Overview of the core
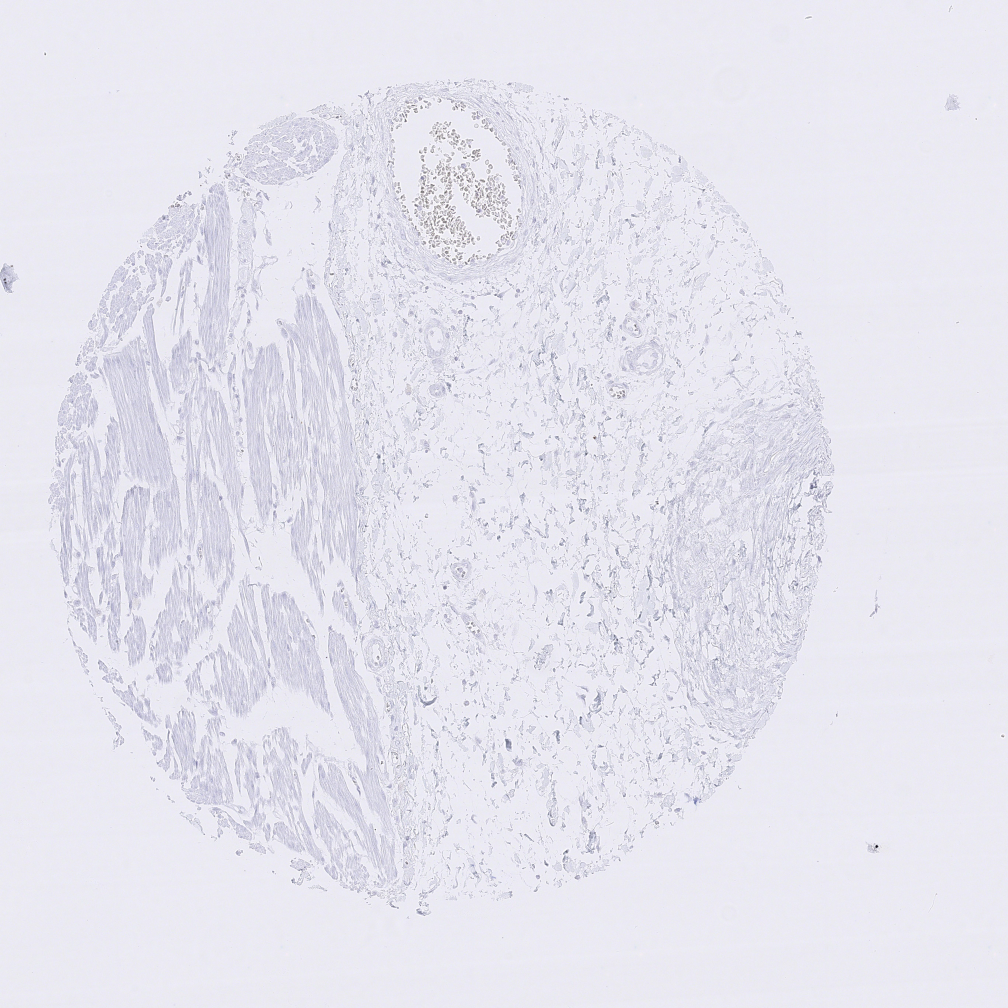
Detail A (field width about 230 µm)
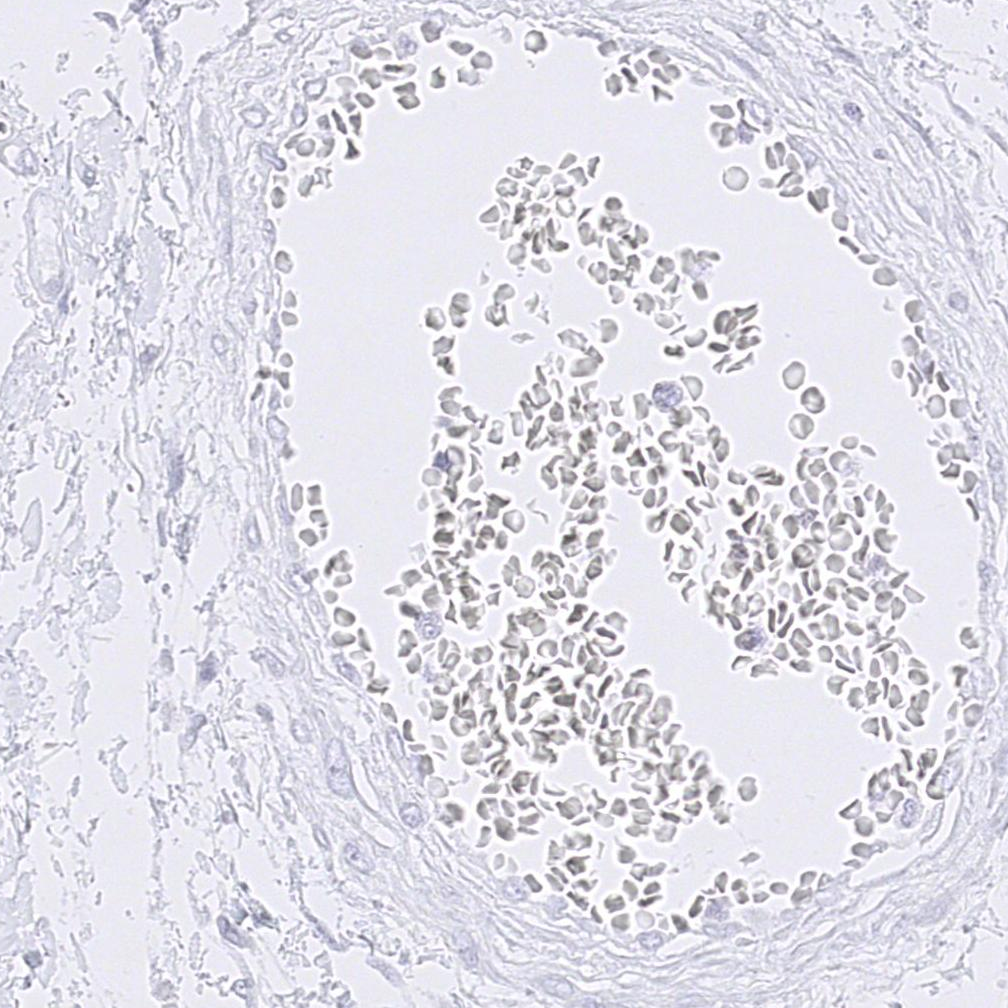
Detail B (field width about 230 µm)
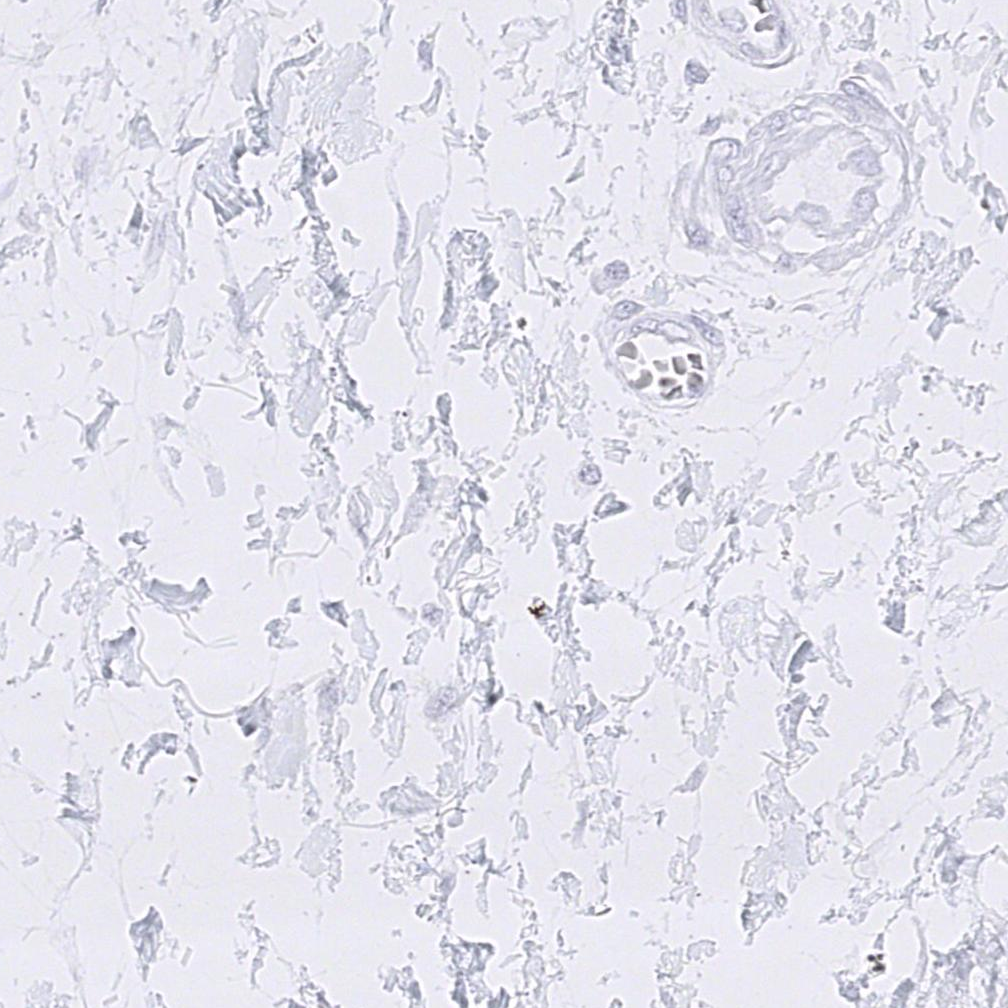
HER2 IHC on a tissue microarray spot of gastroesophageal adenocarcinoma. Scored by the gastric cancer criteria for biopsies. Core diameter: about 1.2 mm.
HER2 IHC score: 0
Interpretation: negative